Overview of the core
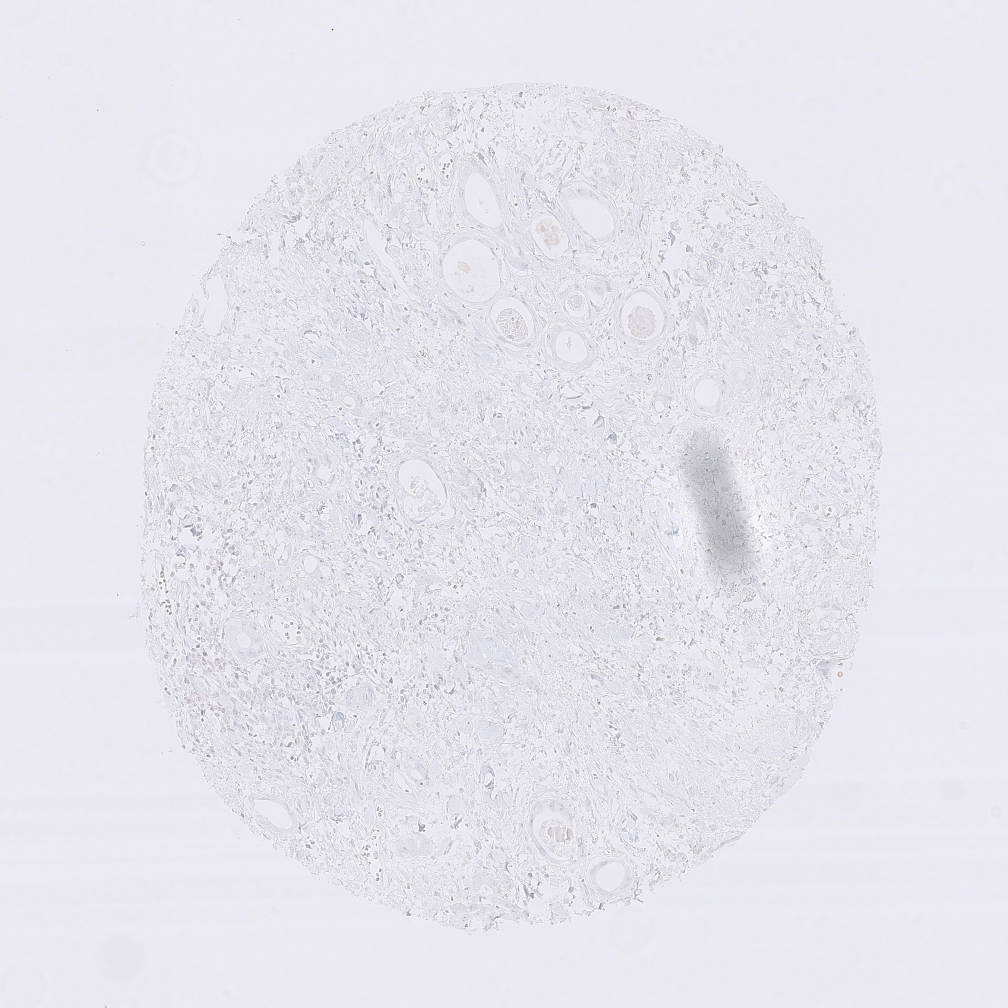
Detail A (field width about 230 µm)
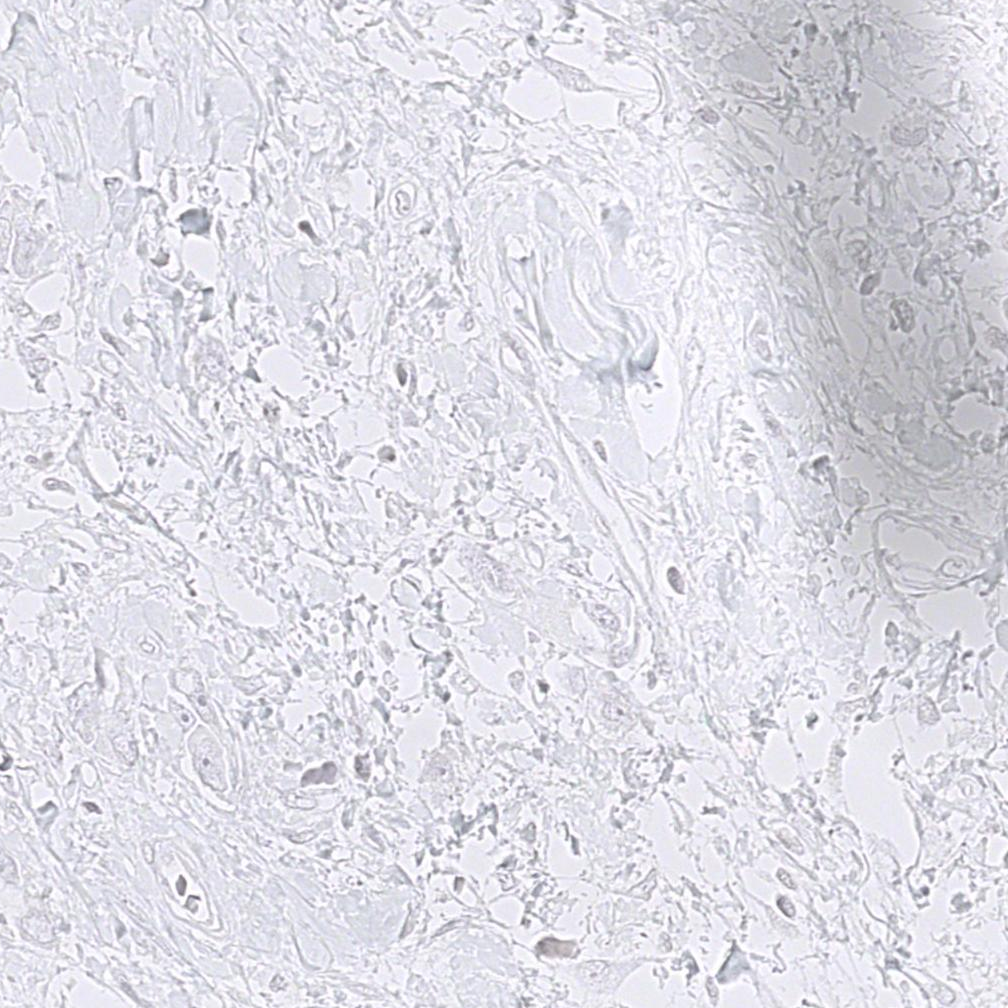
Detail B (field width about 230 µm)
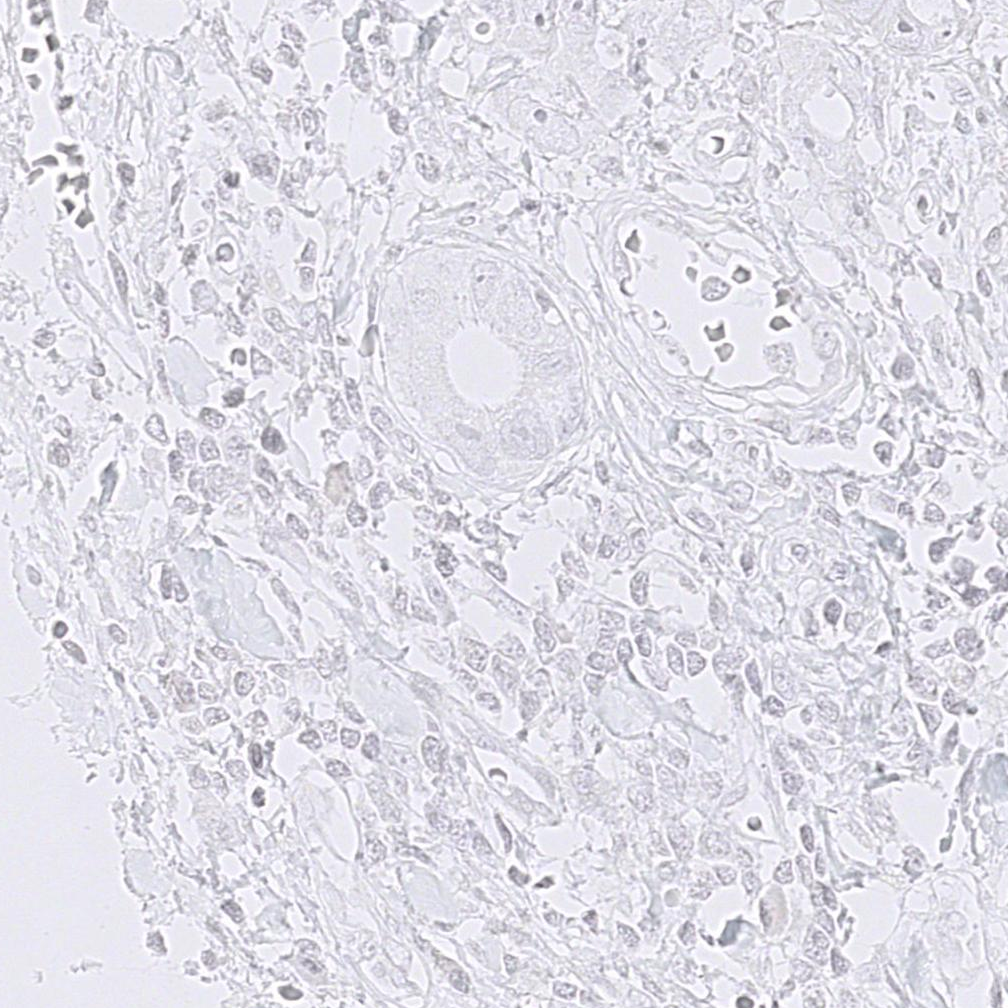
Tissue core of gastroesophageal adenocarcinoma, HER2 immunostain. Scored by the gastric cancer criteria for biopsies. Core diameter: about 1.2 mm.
IHC score: 0
Interpretation: negative